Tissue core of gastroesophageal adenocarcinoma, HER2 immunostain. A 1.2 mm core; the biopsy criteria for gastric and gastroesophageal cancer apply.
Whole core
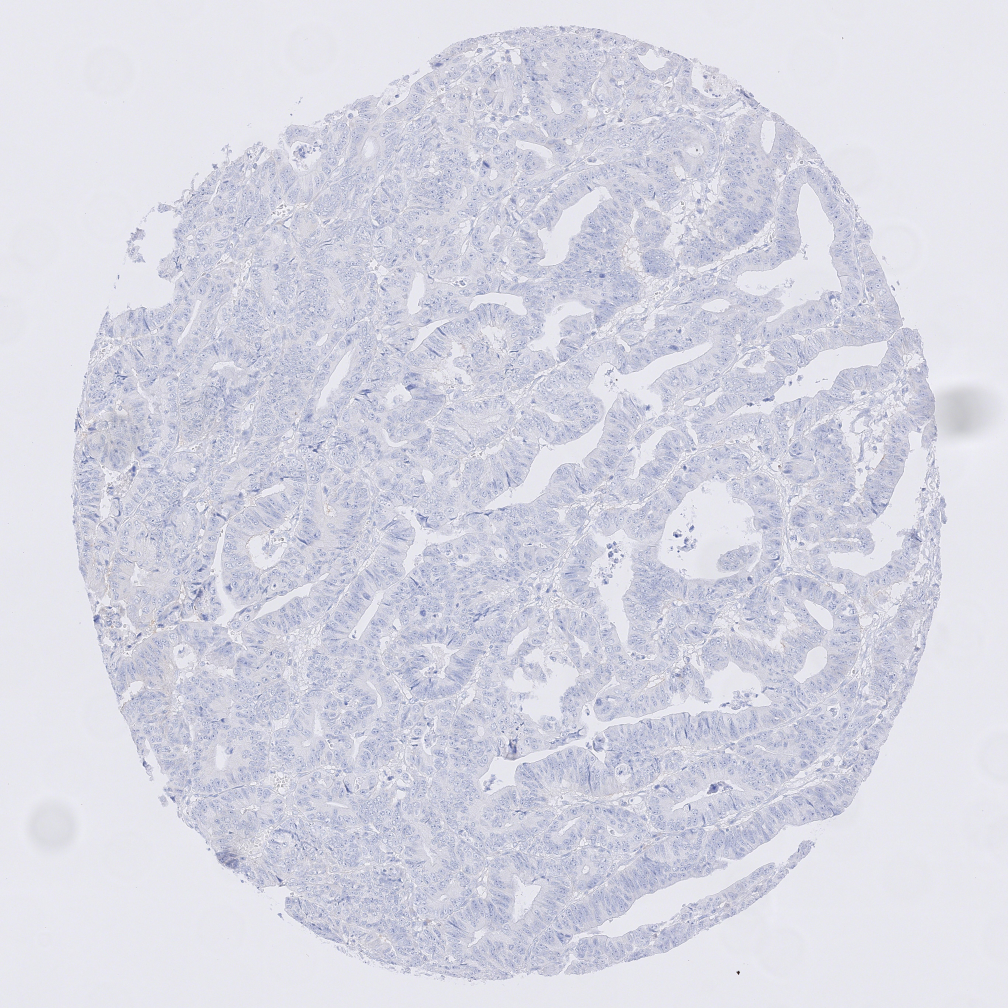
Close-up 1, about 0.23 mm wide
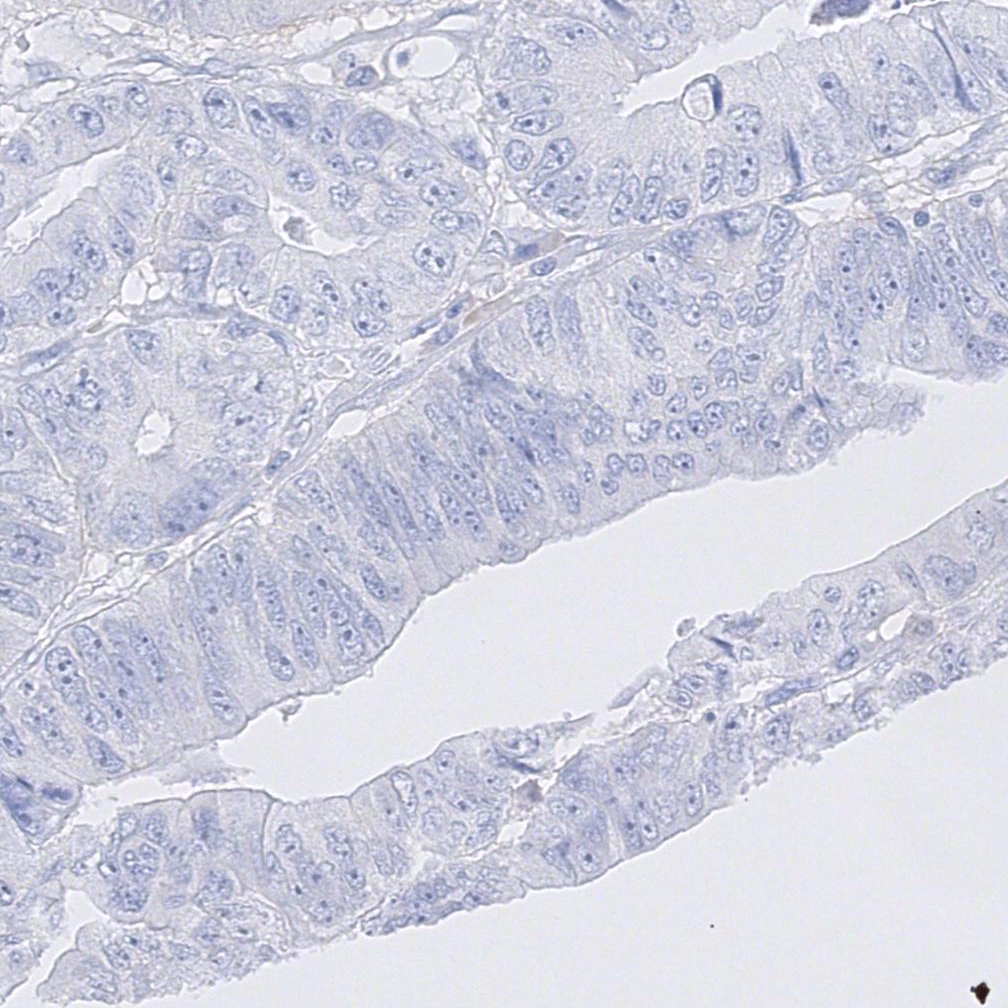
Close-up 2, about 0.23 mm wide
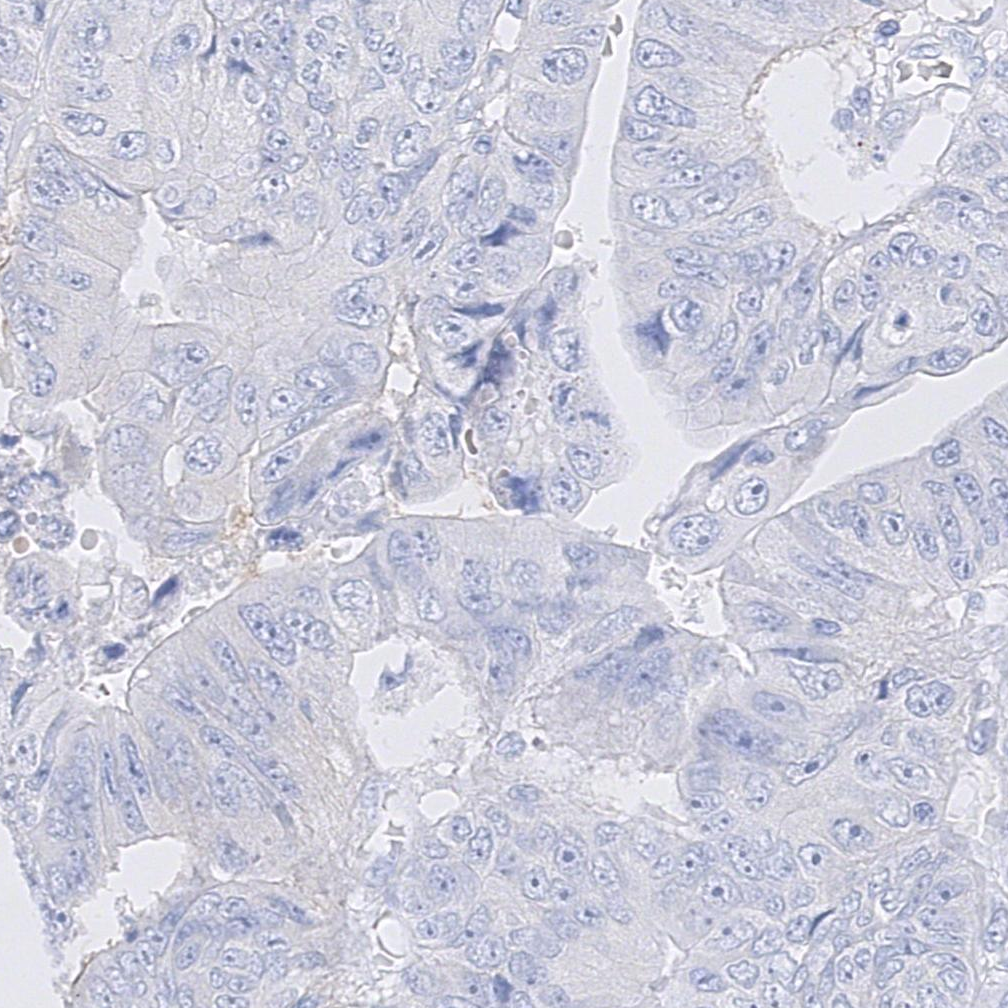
HER2 status: negative.